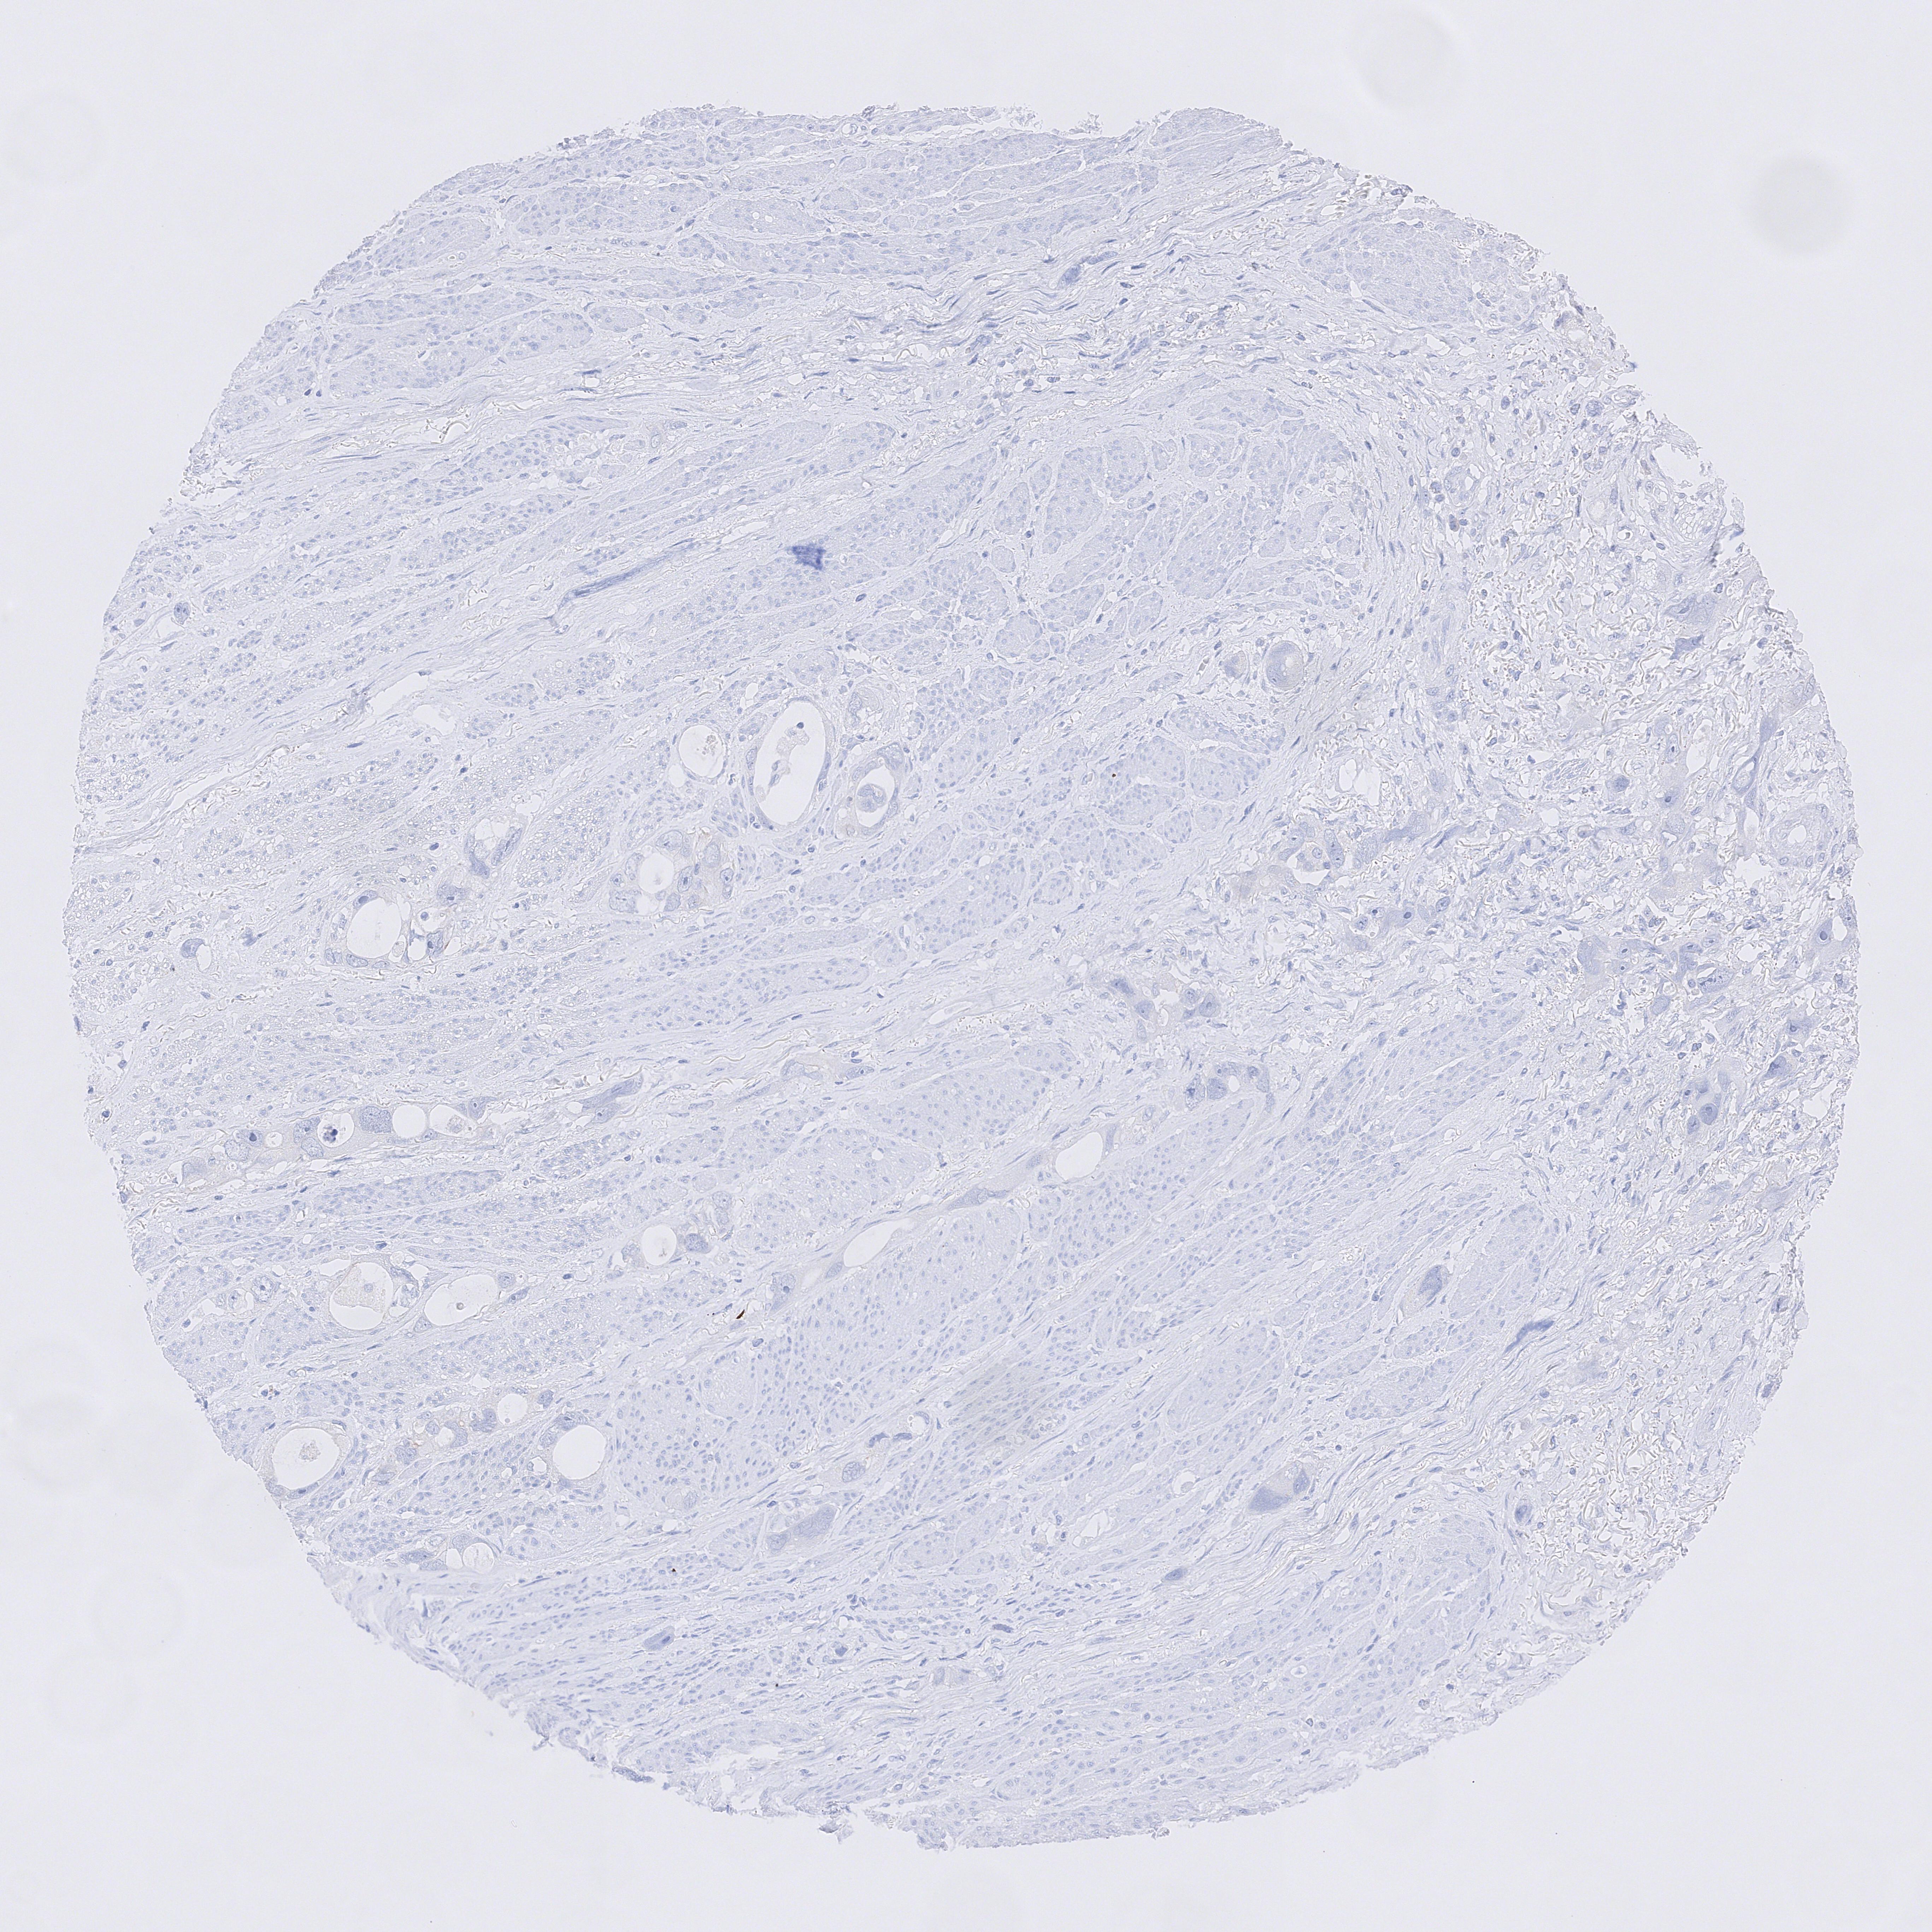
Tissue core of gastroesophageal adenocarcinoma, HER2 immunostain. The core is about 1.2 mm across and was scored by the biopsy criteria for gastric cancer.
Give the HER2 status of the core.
The core is HER2-negative.